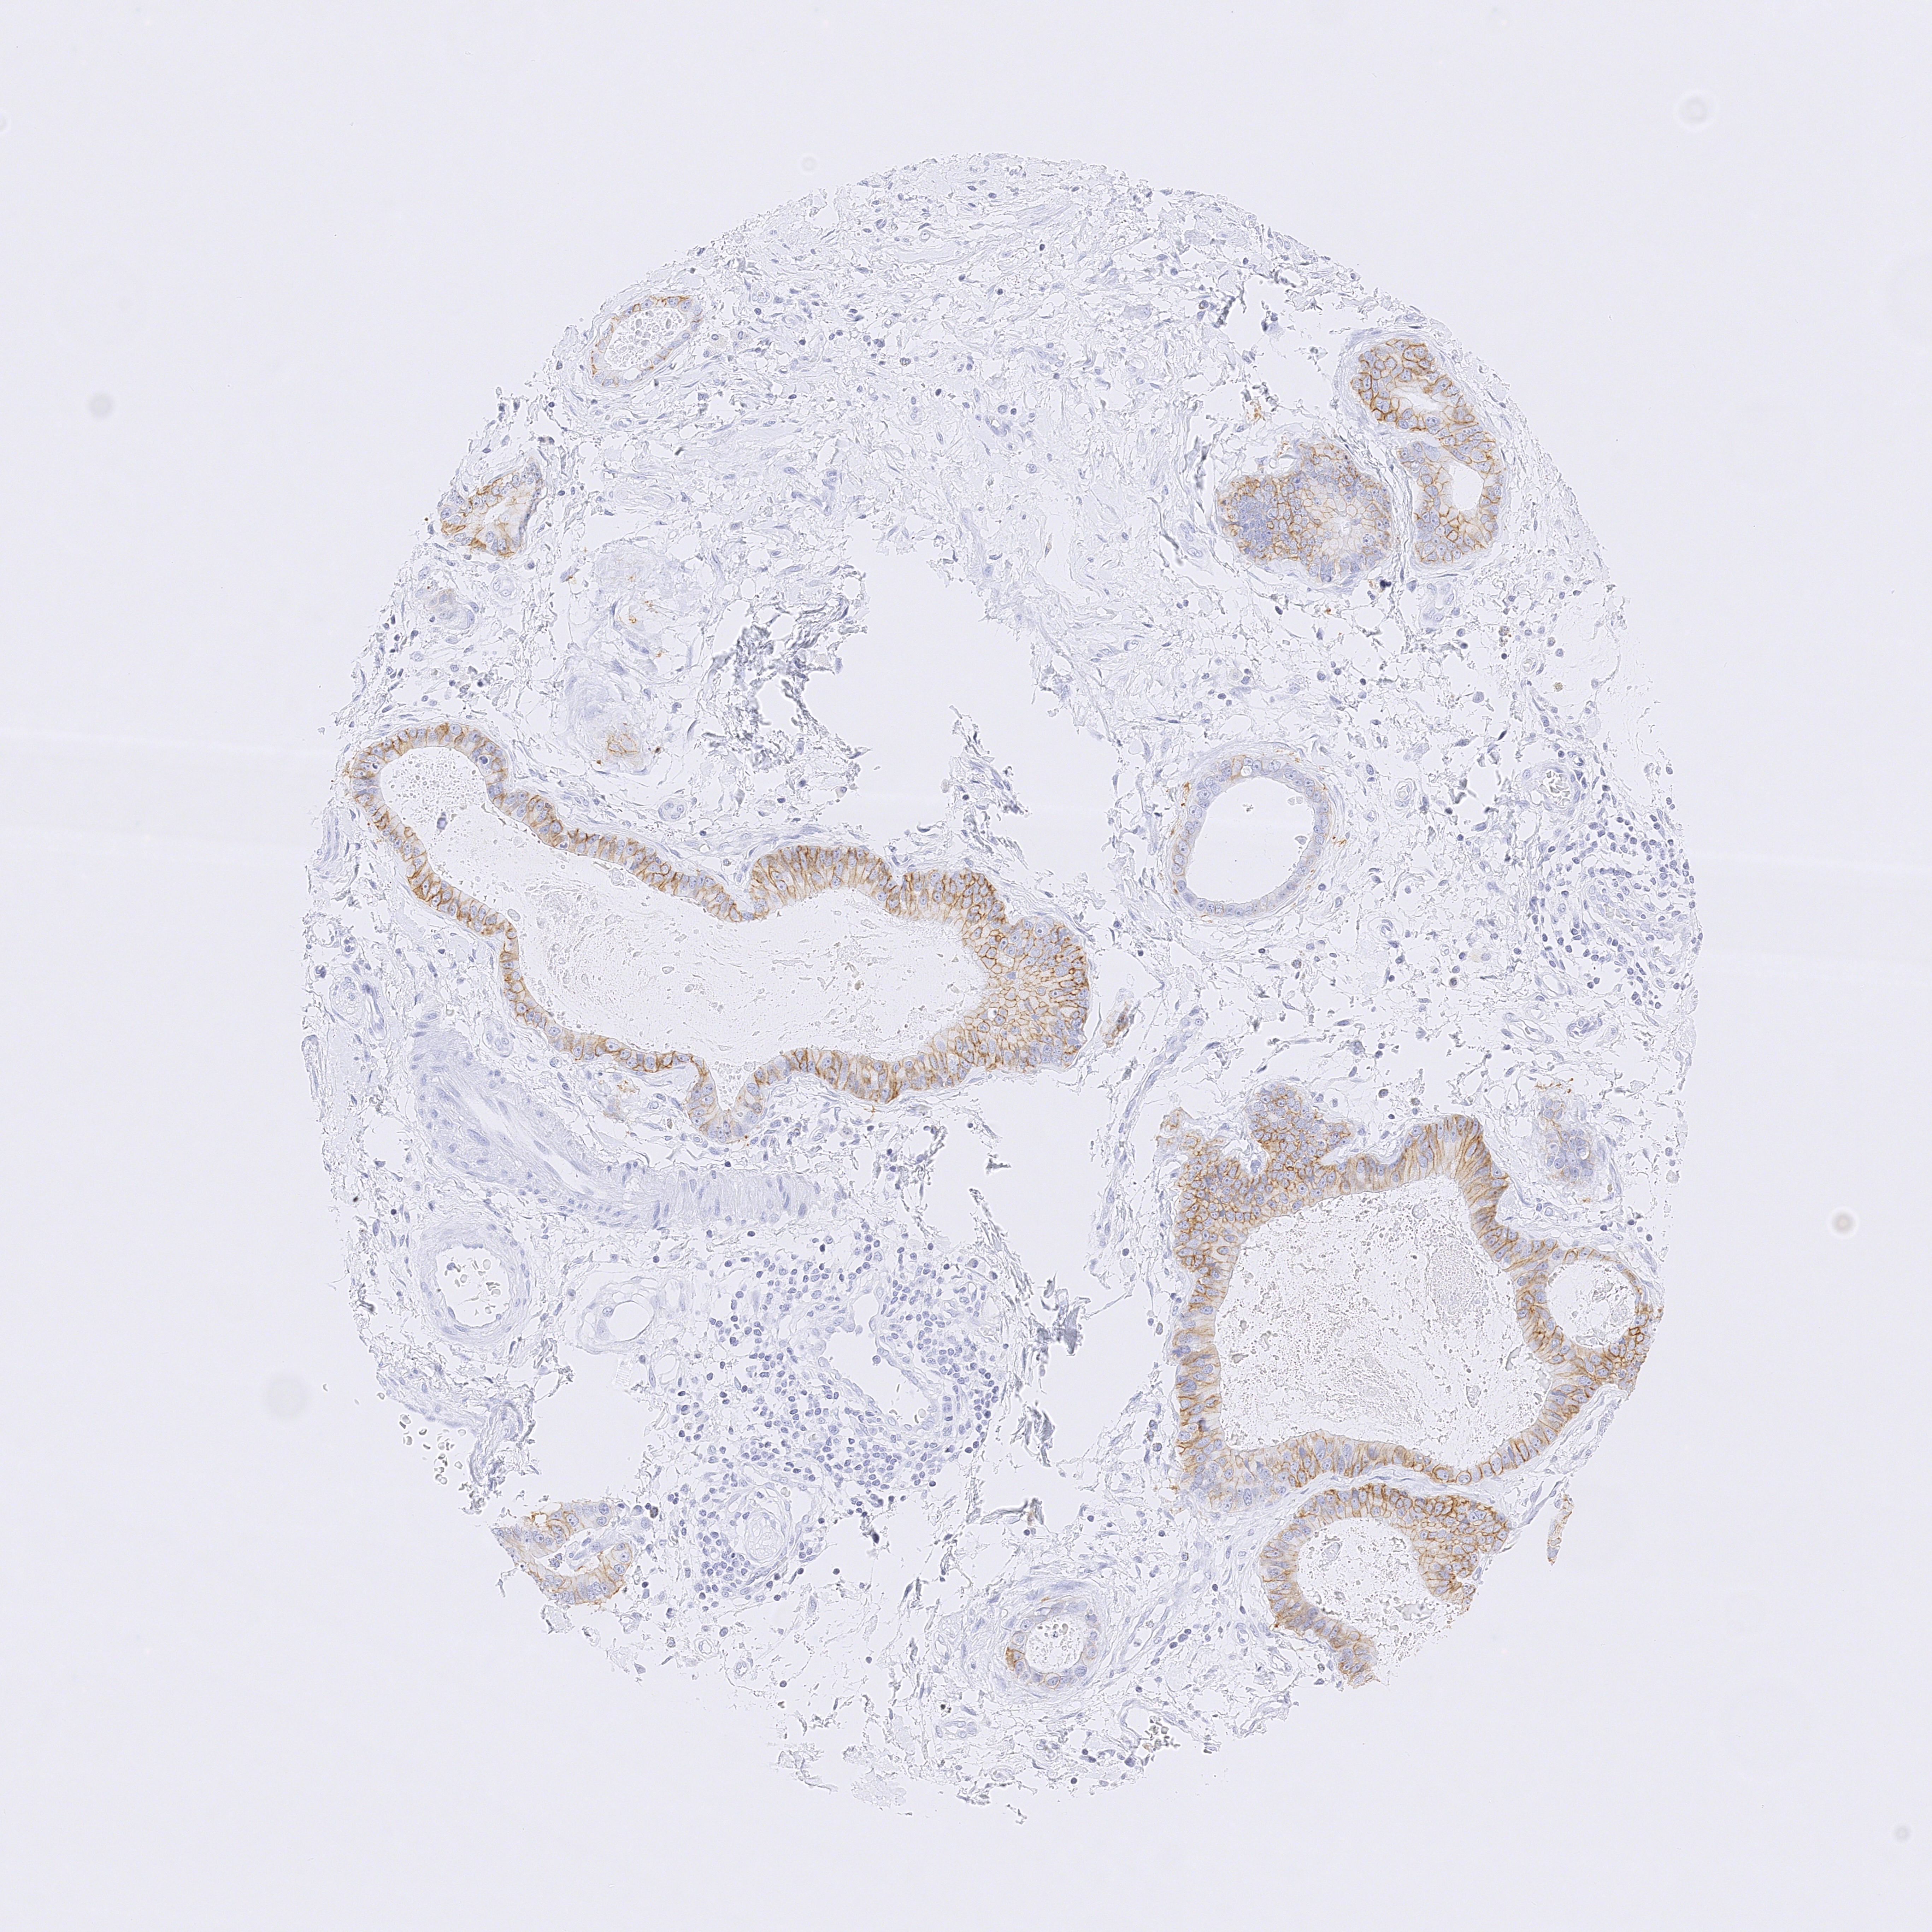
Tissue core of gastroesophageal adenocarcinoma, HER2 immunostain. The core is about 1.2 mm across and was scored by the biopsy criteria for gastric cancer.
IHC score 2+, equivocal.
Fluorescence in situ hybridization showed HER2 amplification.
Final HER2 status: positive.